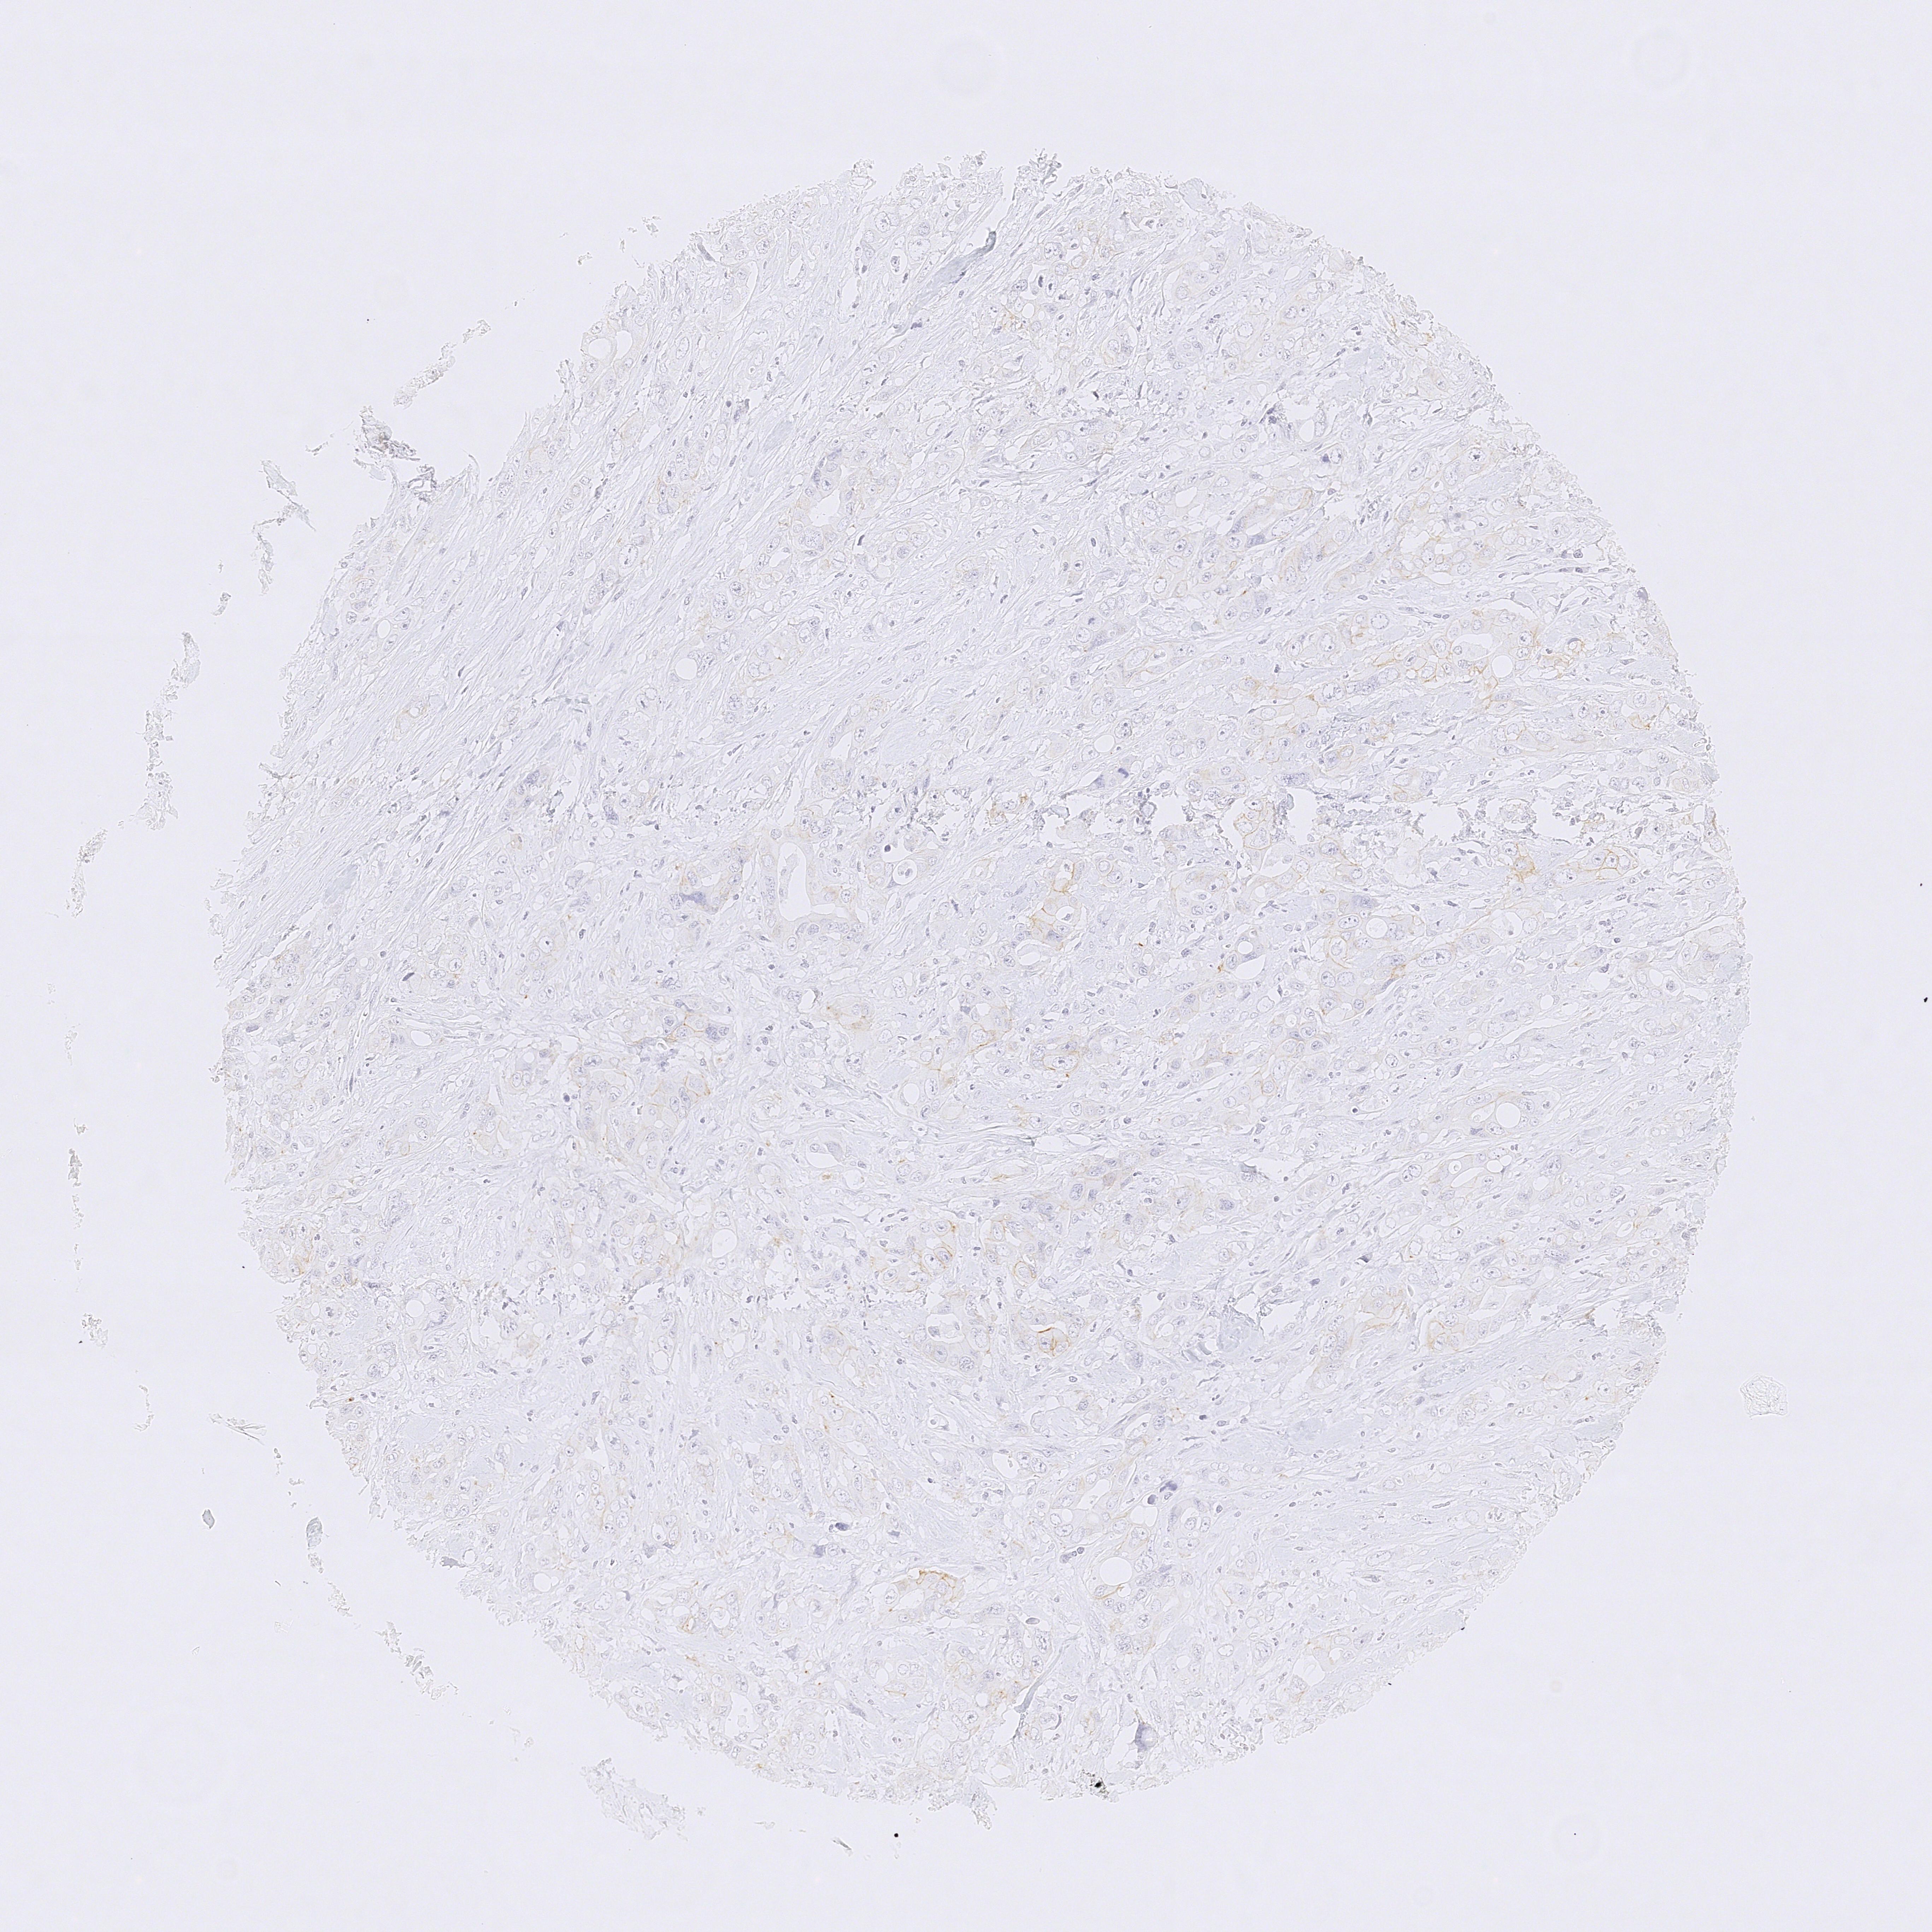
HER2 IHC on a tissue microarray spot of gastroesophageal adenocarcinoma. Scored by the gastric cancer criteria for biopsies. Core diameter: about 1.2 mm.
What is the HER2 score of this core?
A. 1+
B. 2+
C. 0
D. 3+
C. 0